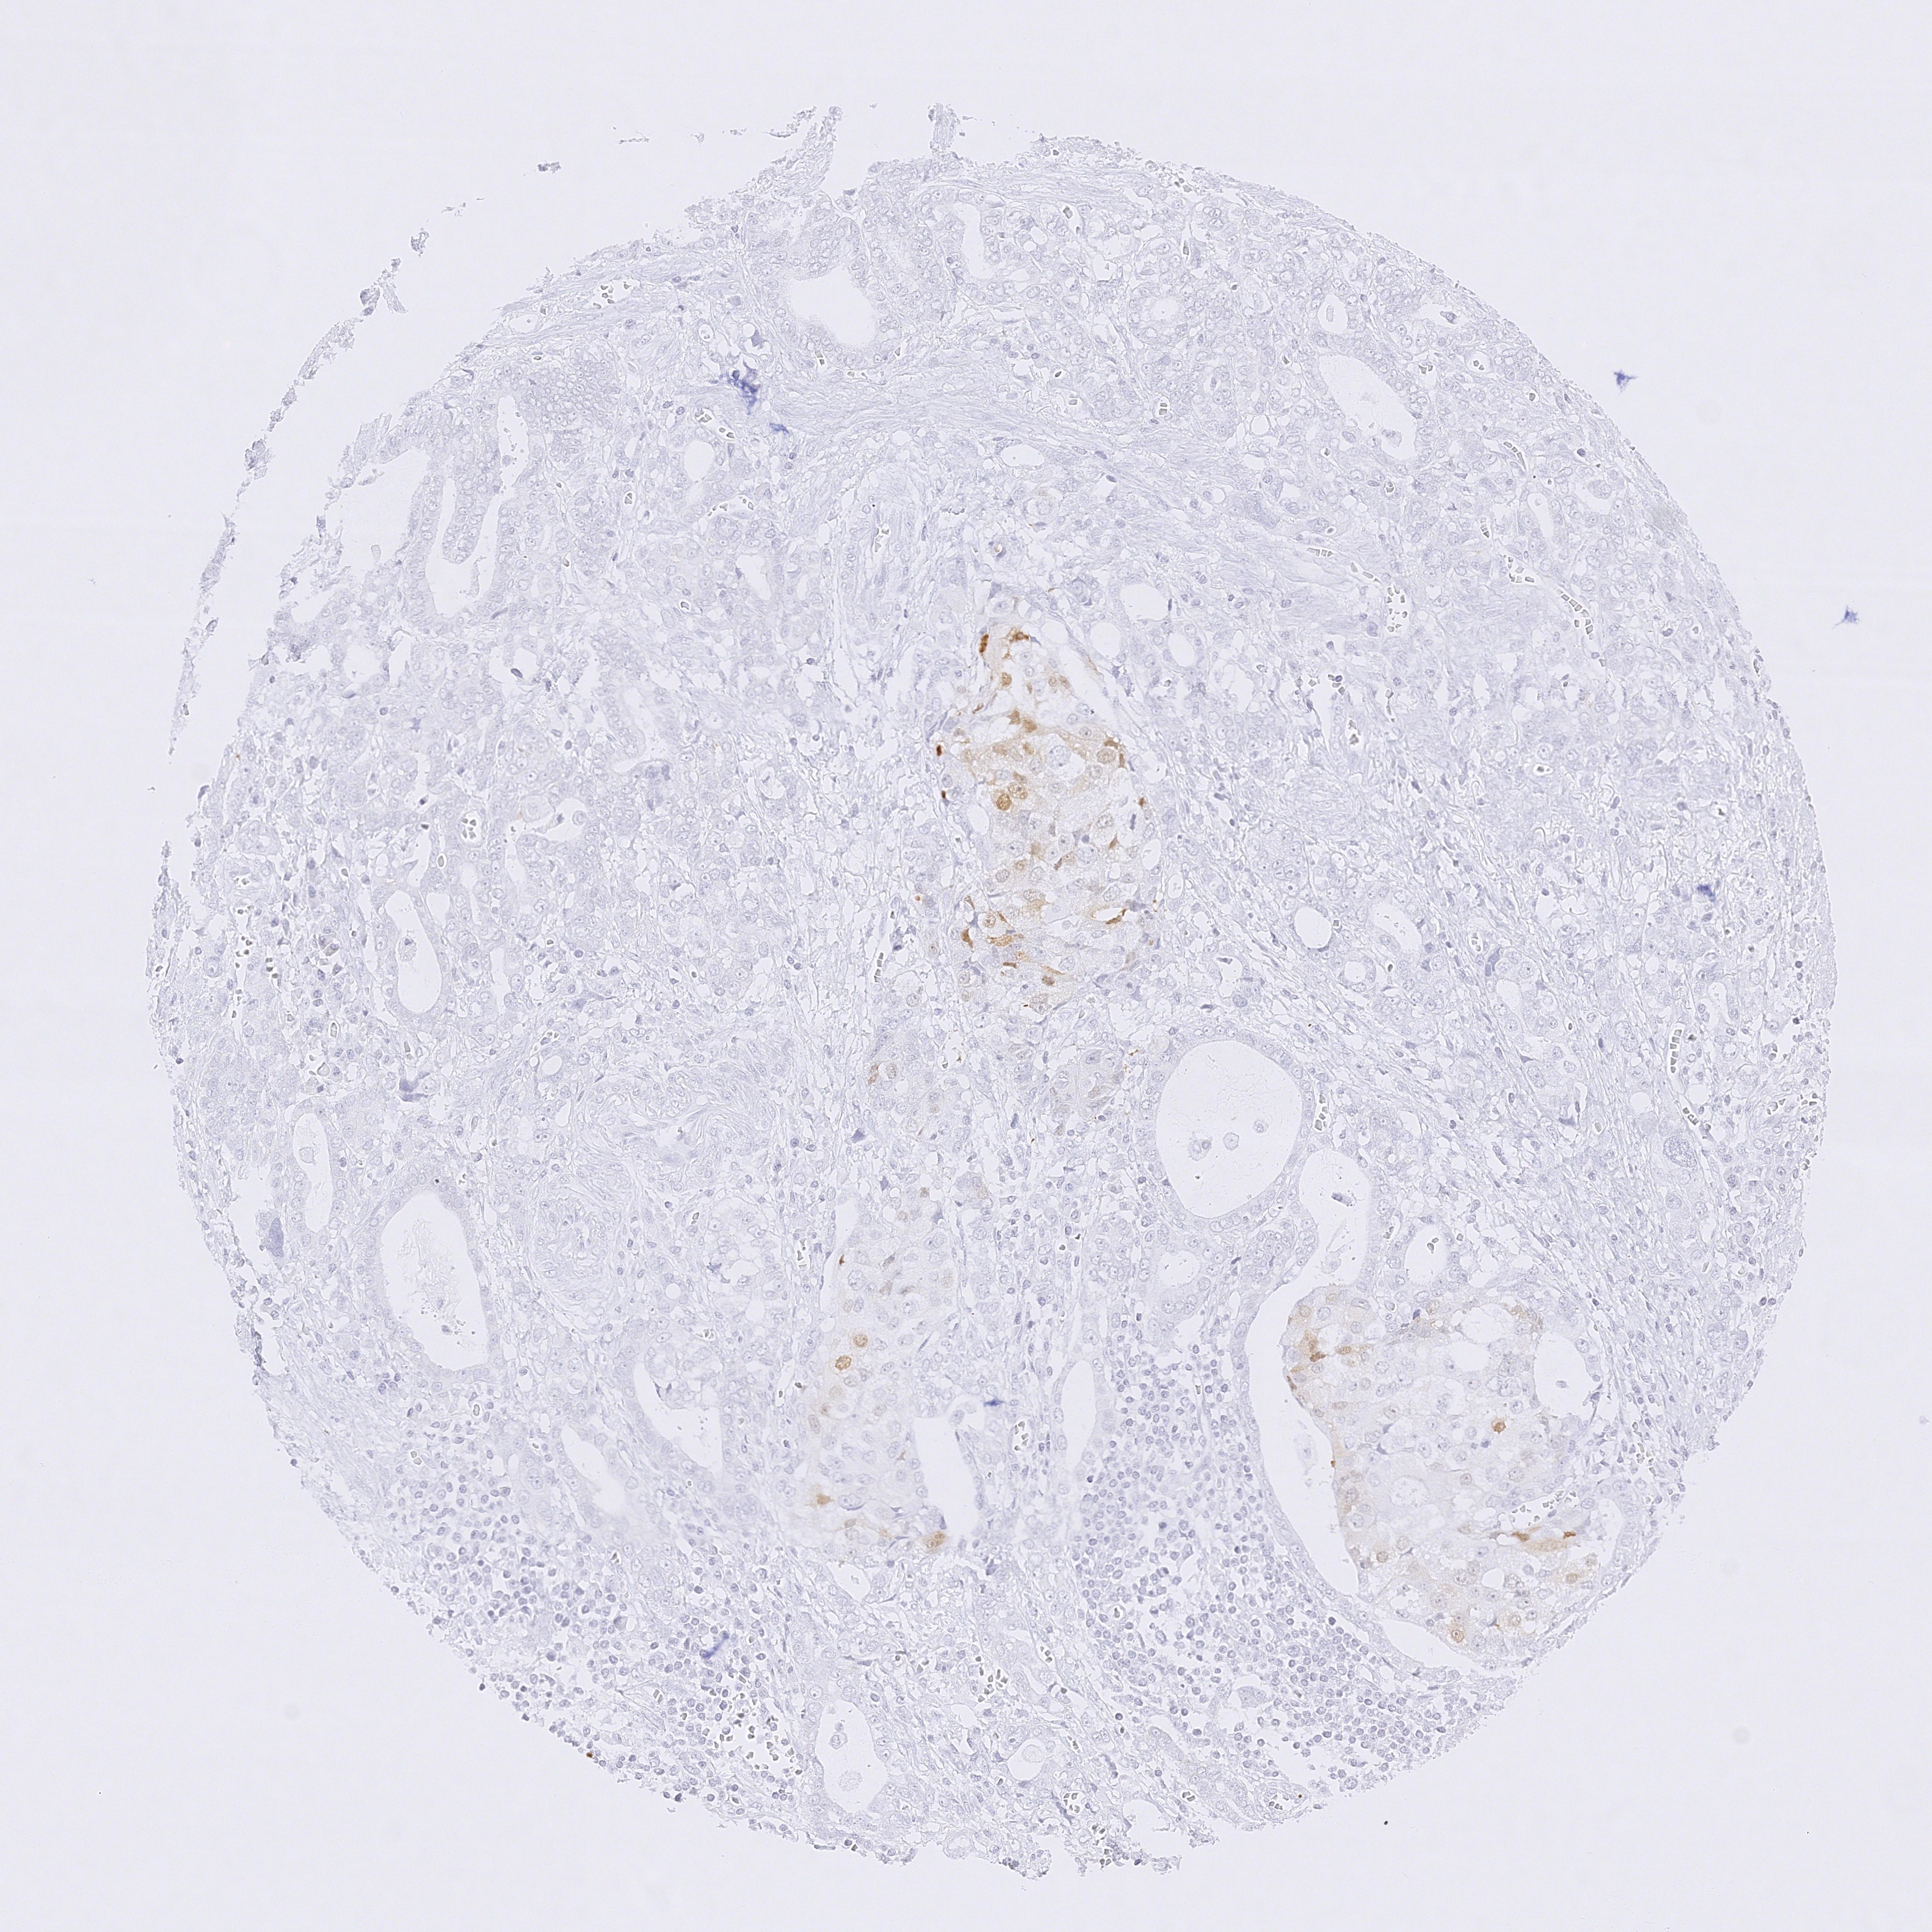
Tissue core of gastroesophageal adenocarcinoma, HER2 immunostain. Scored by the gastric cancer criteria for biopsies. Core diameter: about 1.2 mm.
{"her2_score": "1+", "interpretation": "negative"}